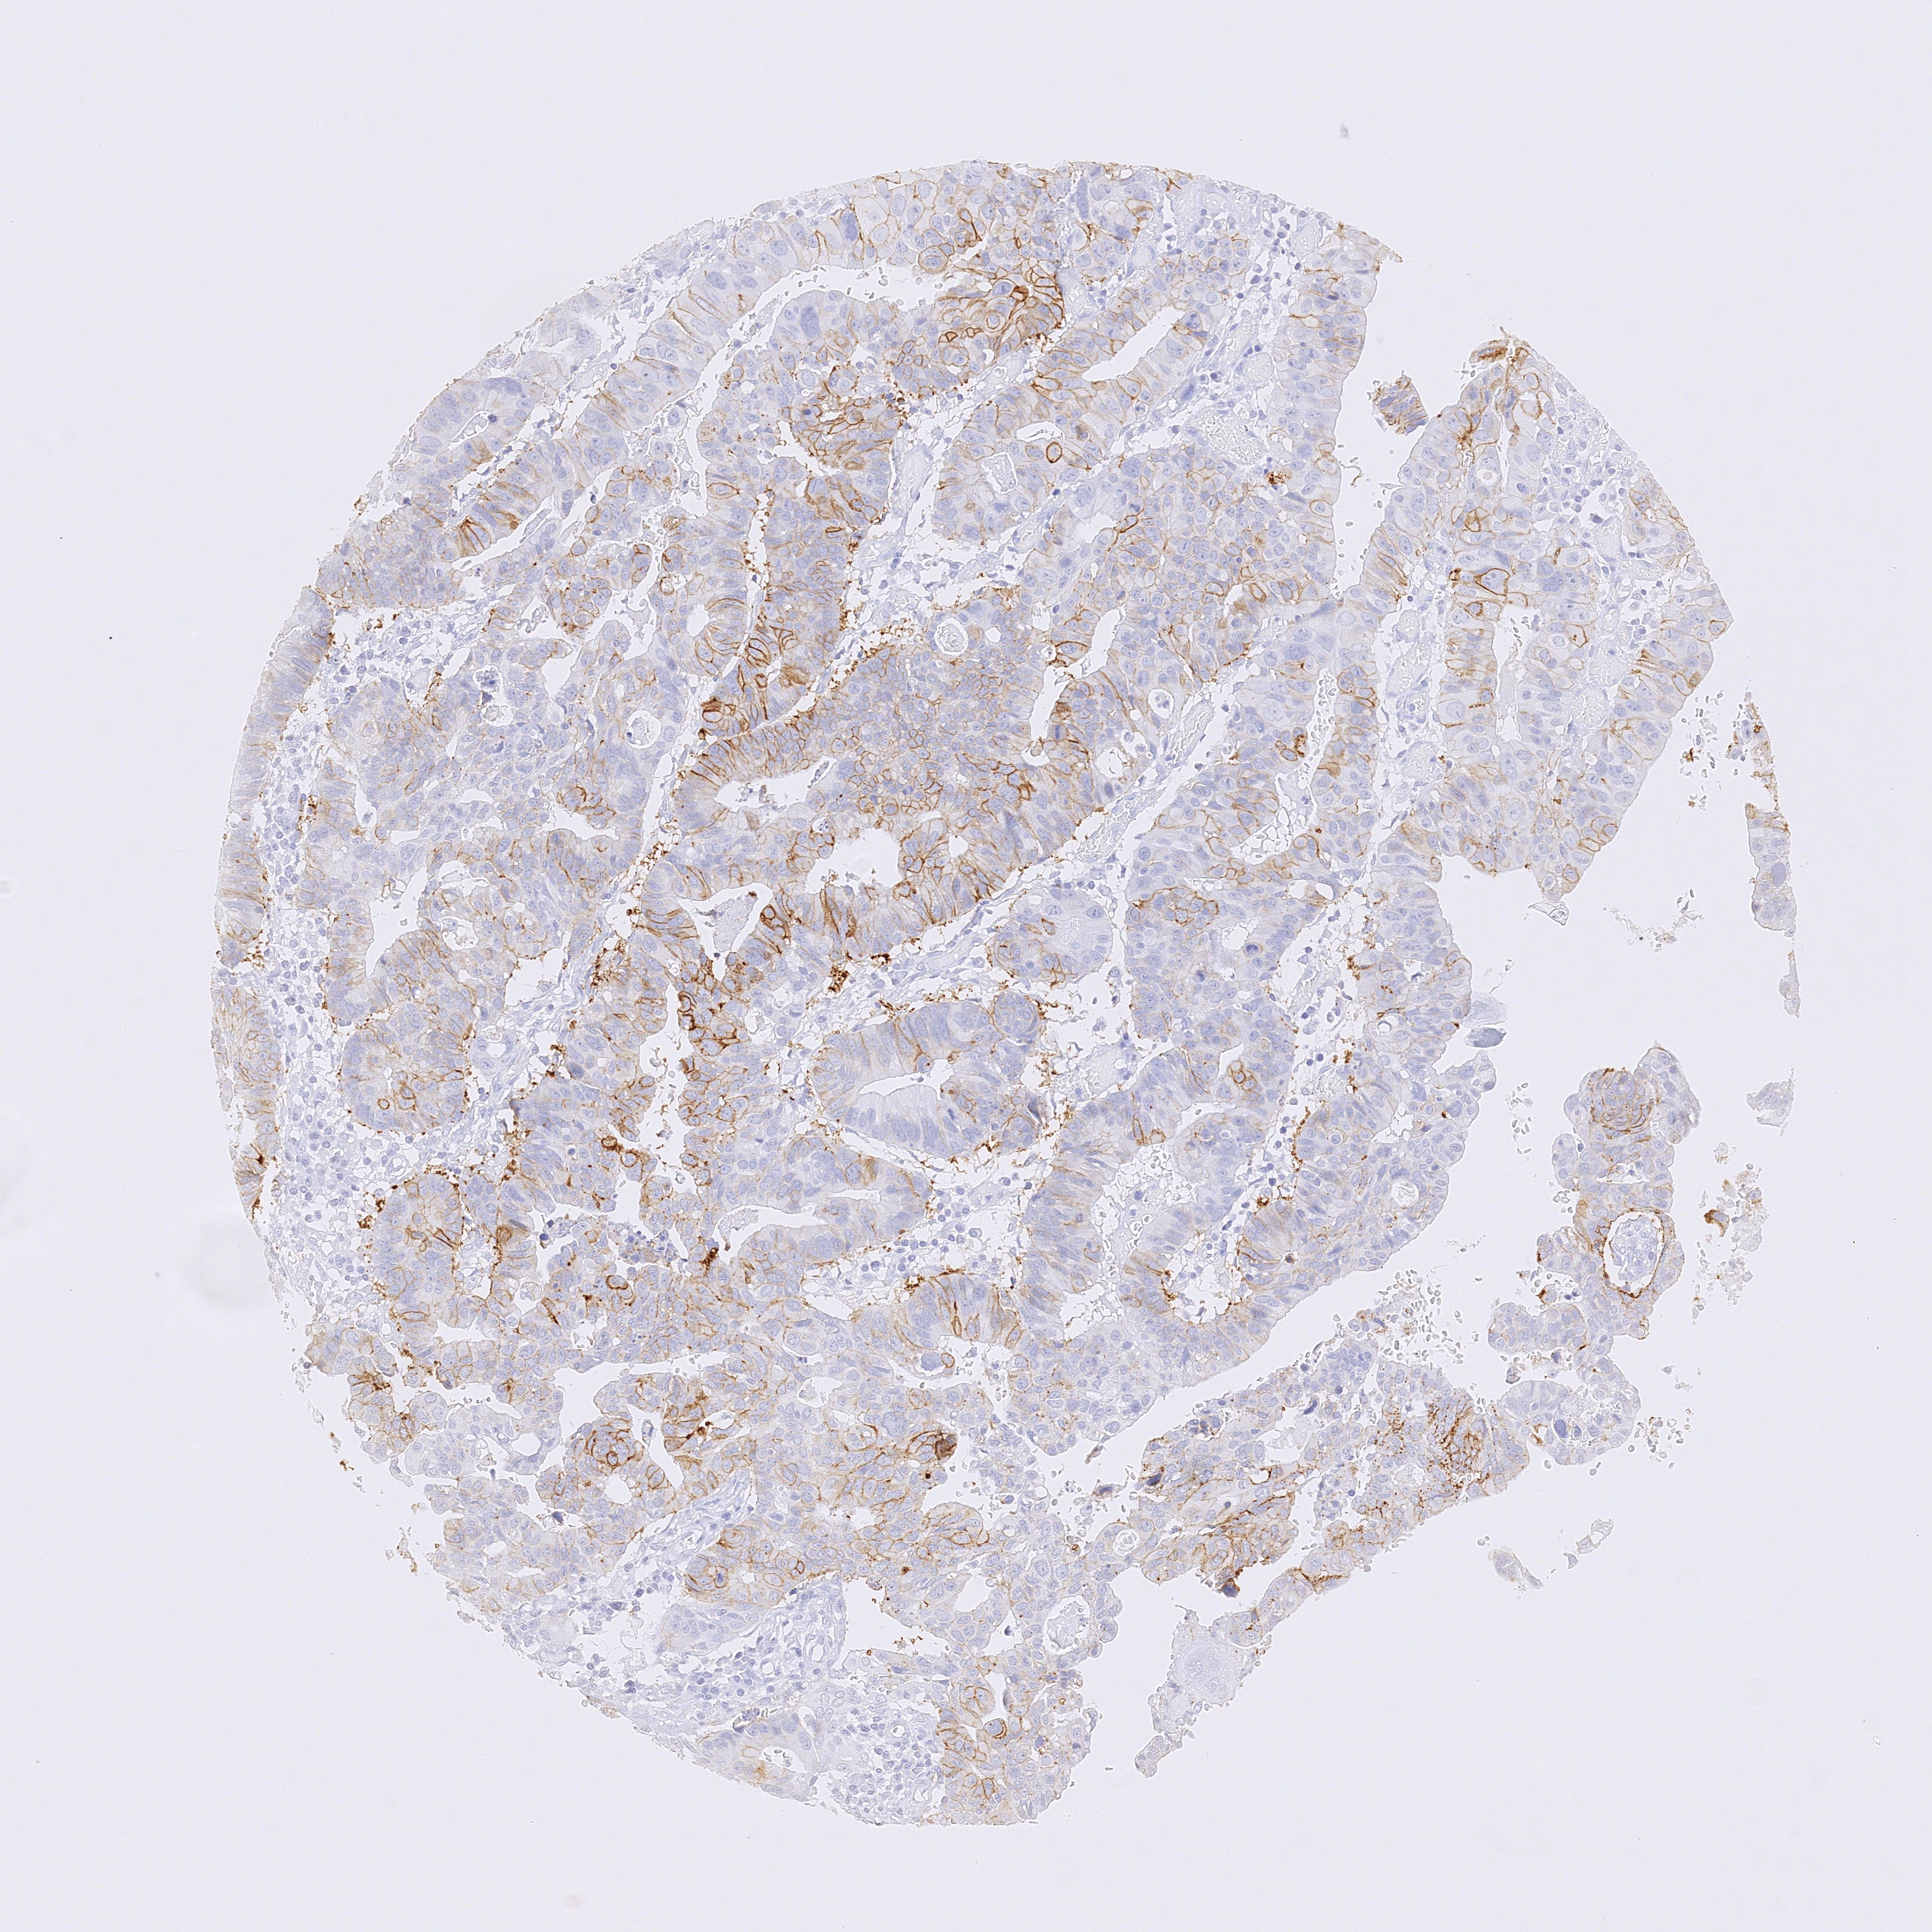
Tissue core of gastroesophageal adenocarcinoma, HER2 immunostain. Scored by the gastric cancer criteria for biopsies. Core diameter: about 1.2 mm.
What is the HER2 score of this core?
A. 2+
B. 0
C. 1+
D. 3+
A. 2+
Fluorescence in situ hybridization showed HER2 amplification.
Final HER2 status: positive.